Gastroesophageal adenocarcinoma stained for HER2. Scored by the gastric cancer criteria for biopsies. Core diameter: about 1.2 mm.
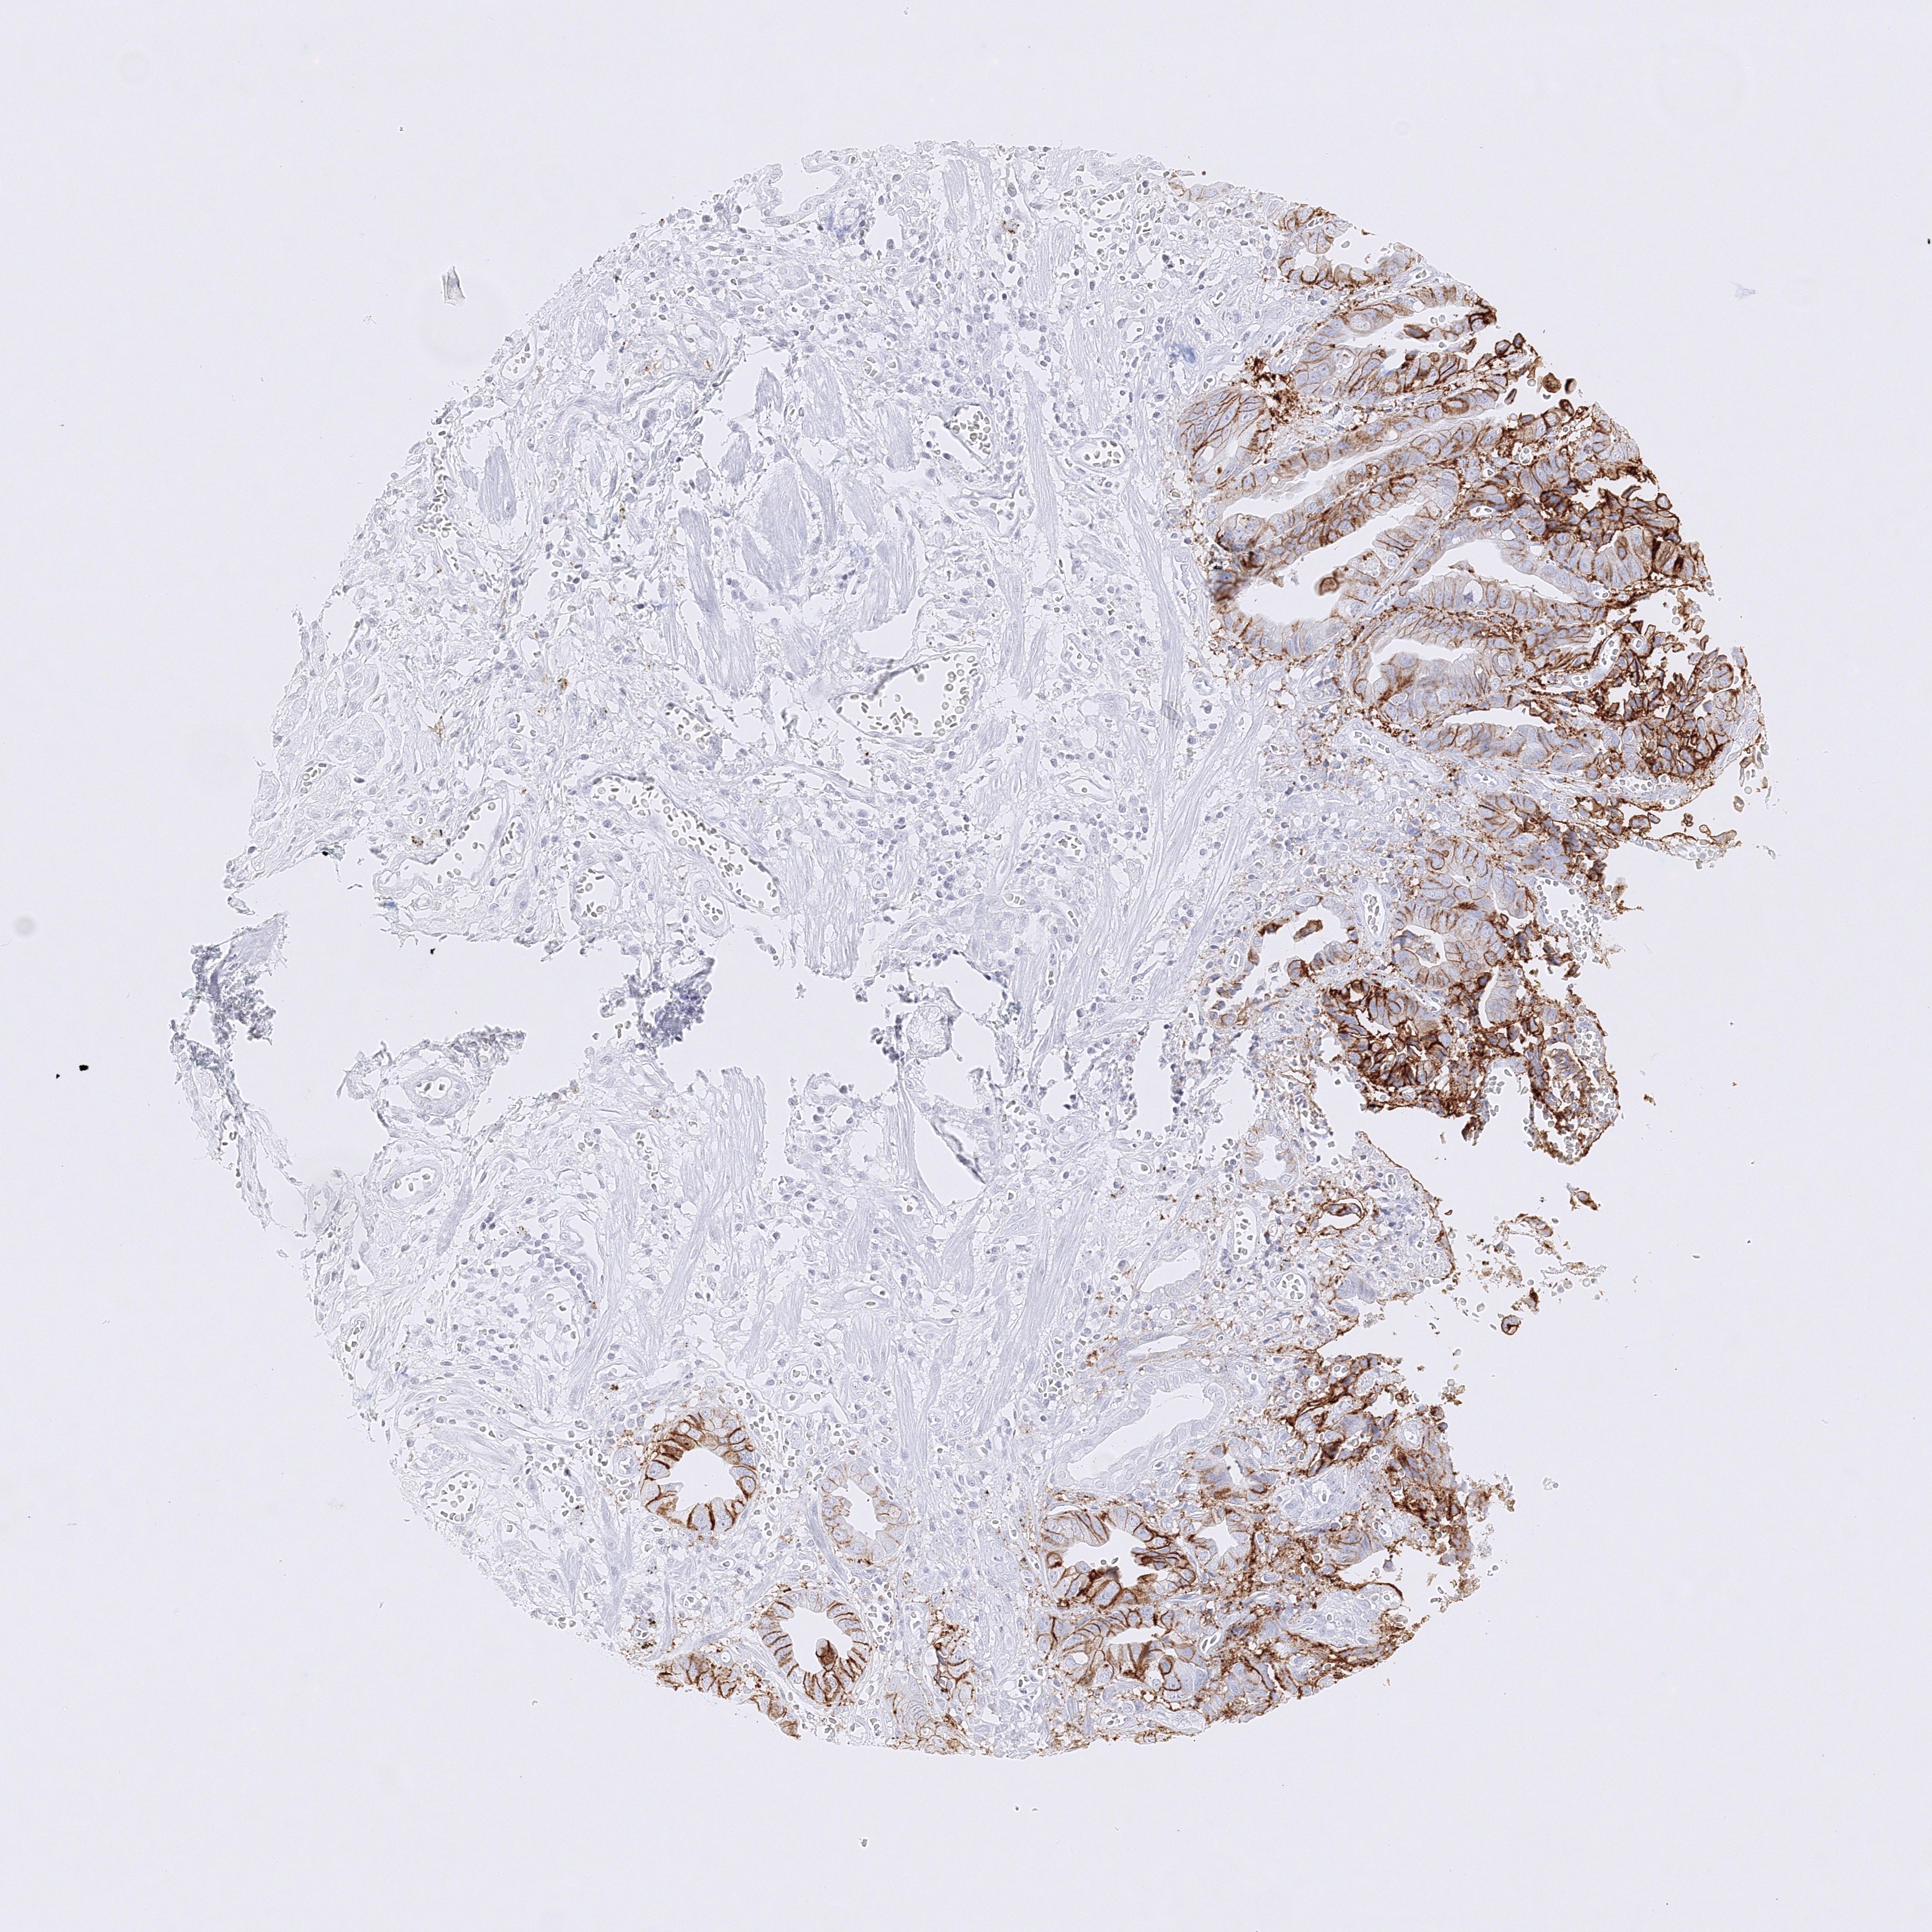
HER2 IHC score: 3+ (positive).